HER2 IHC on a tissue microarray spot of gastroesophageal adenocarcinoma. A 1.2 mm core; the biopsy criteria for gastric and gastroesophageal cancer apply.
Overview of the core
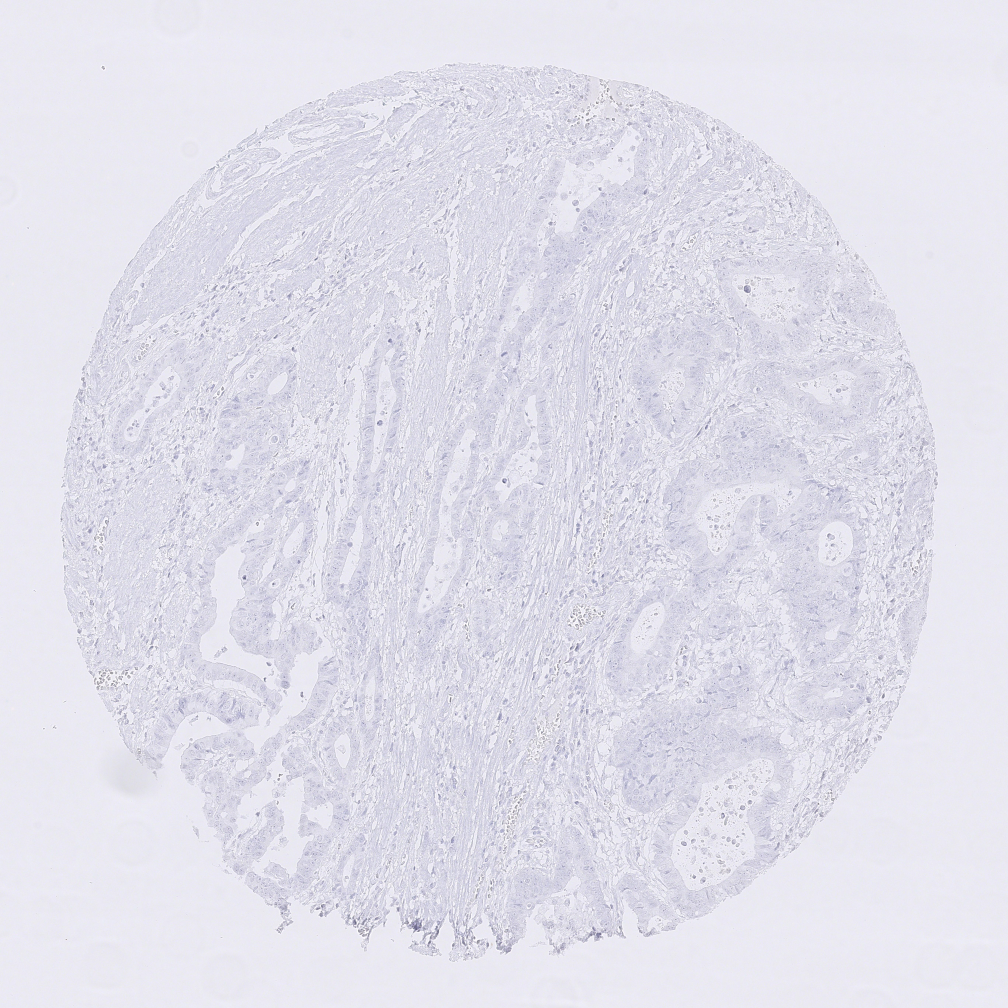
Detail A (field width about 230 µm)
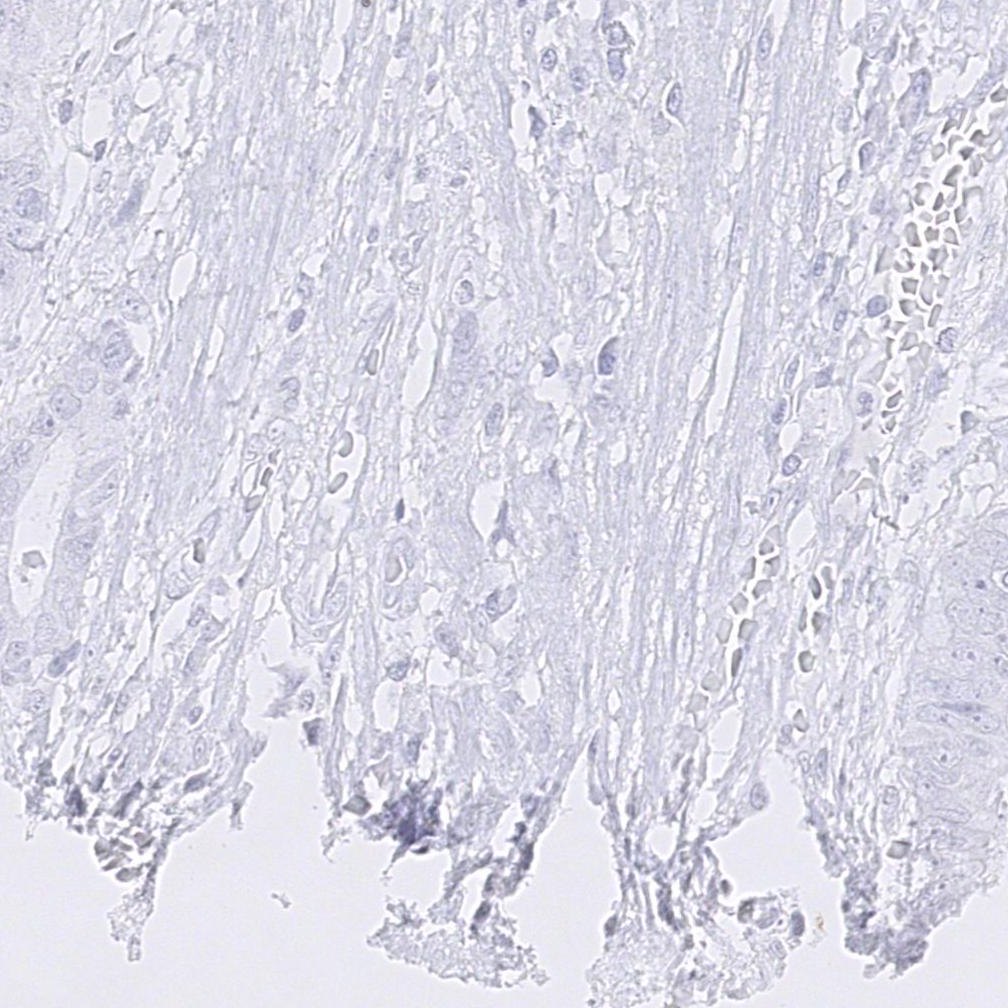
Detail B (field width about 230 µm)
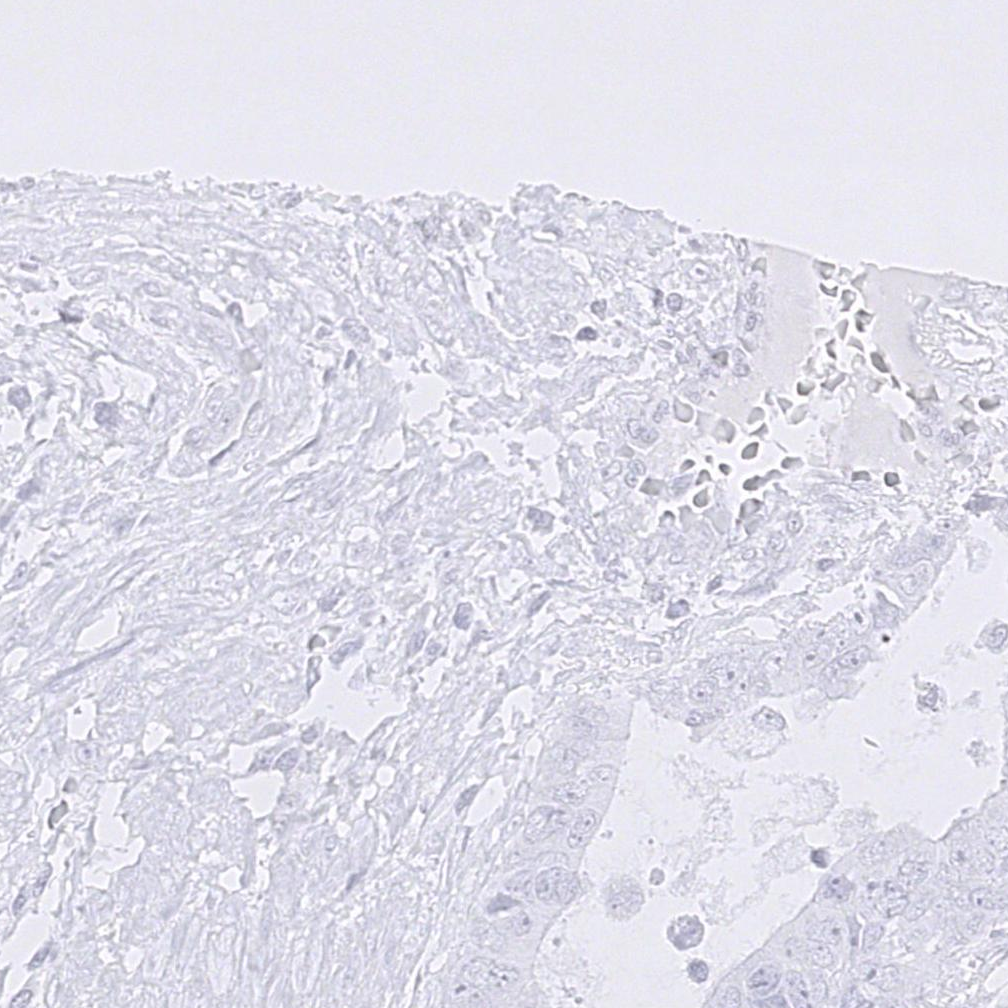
{"her2_ihc_score": "0", "interpretation": "negative"}